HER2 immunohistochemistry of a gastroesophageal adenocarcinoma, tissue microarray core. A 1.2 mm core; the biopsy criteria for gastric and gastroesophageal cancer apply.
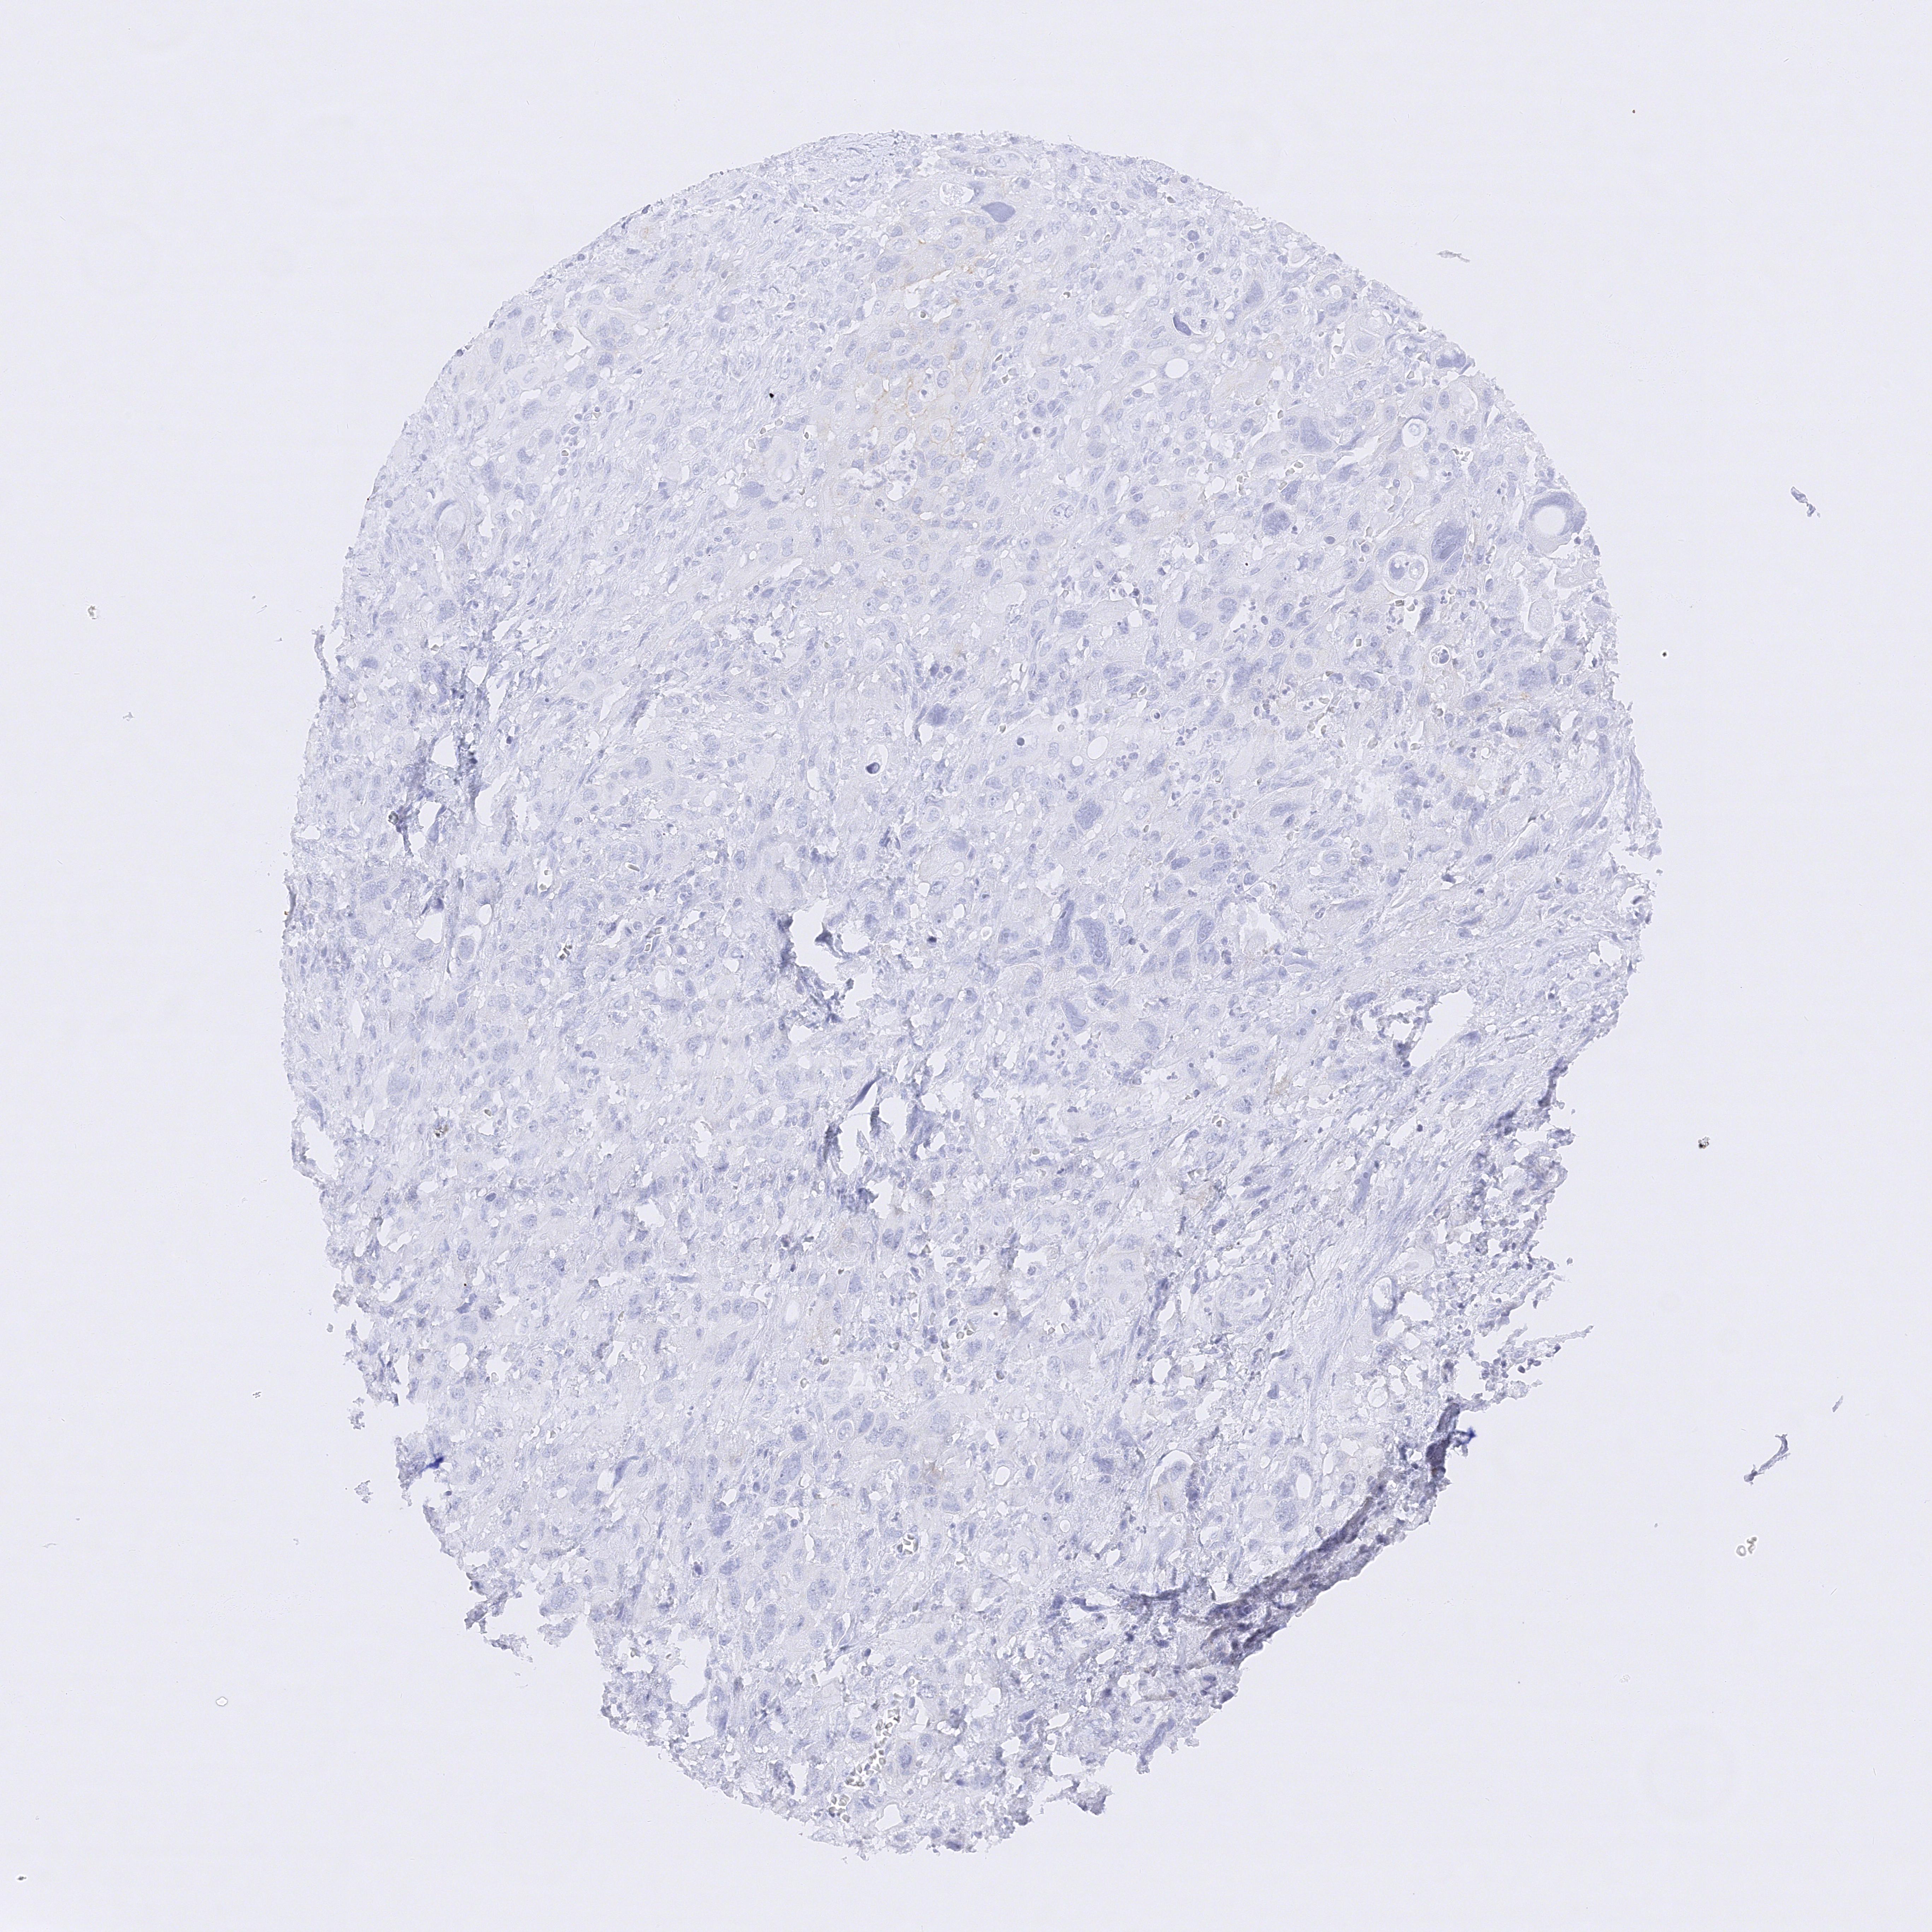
{"her2_score": "0", "interpretation": "negative"}